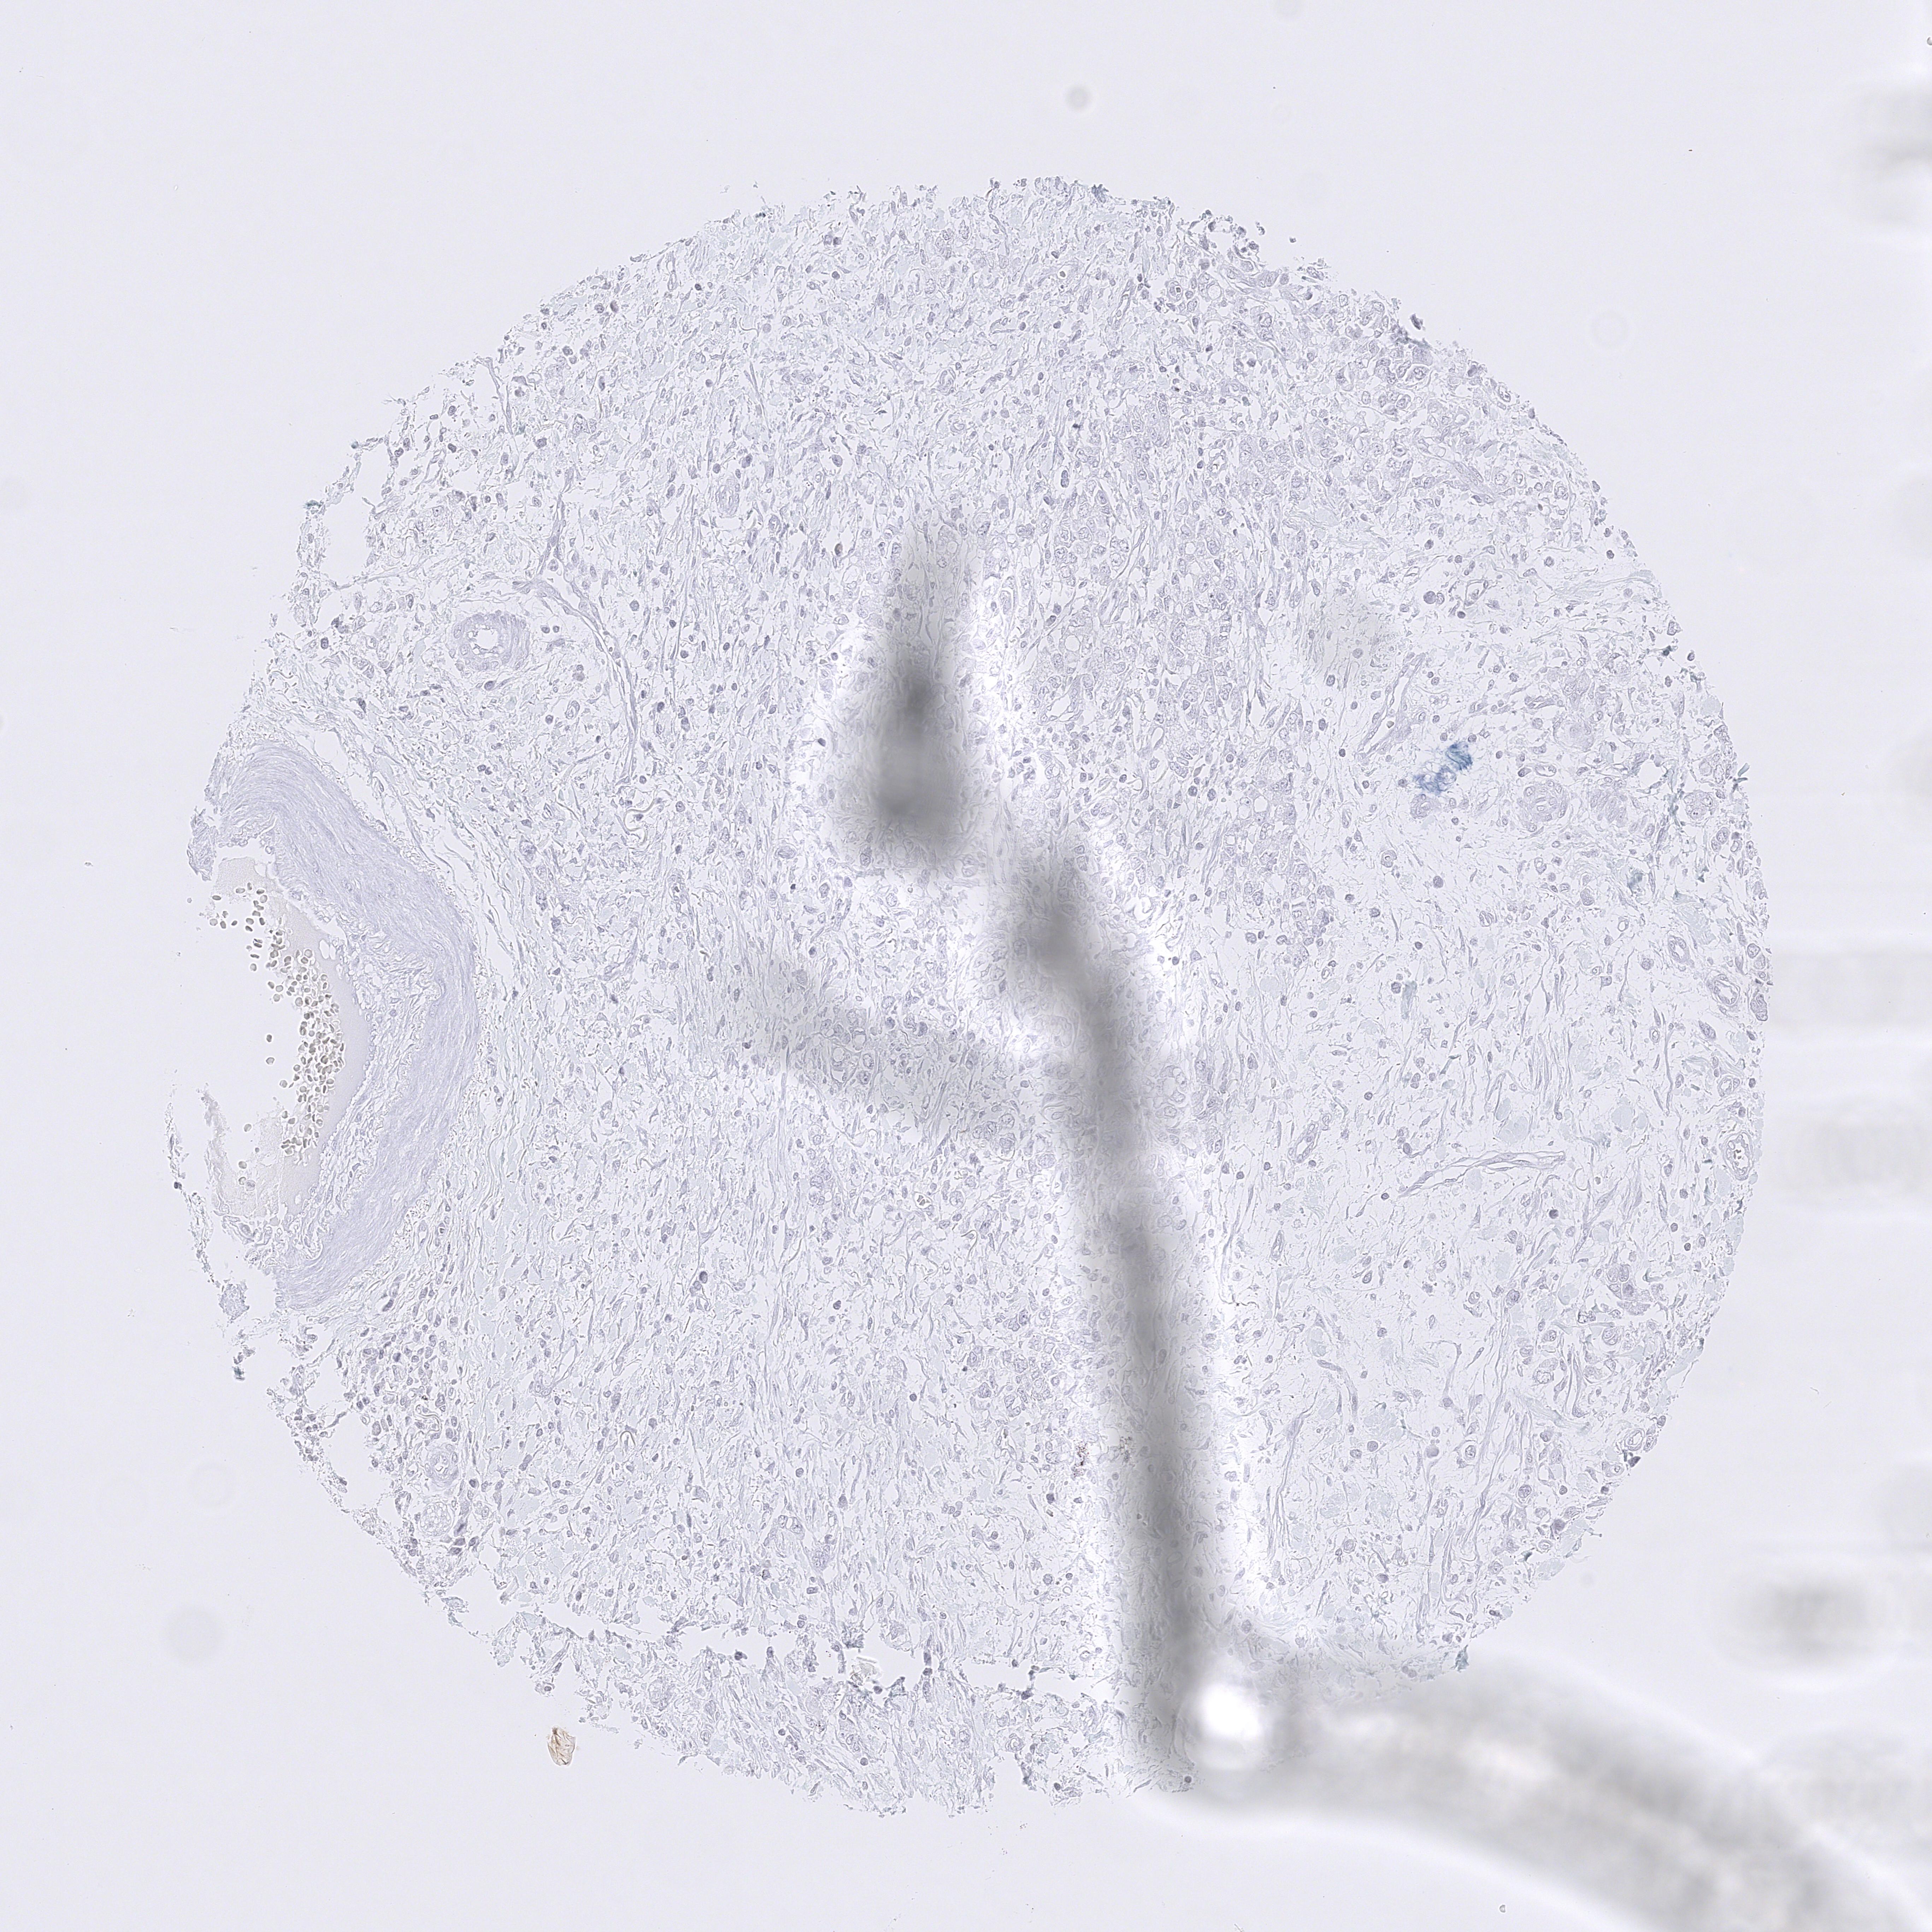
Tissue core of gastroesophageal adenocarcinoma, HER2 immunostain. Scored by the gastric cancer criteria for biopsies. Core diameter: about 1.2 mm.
HER2 score: 0
Interpretation: negative